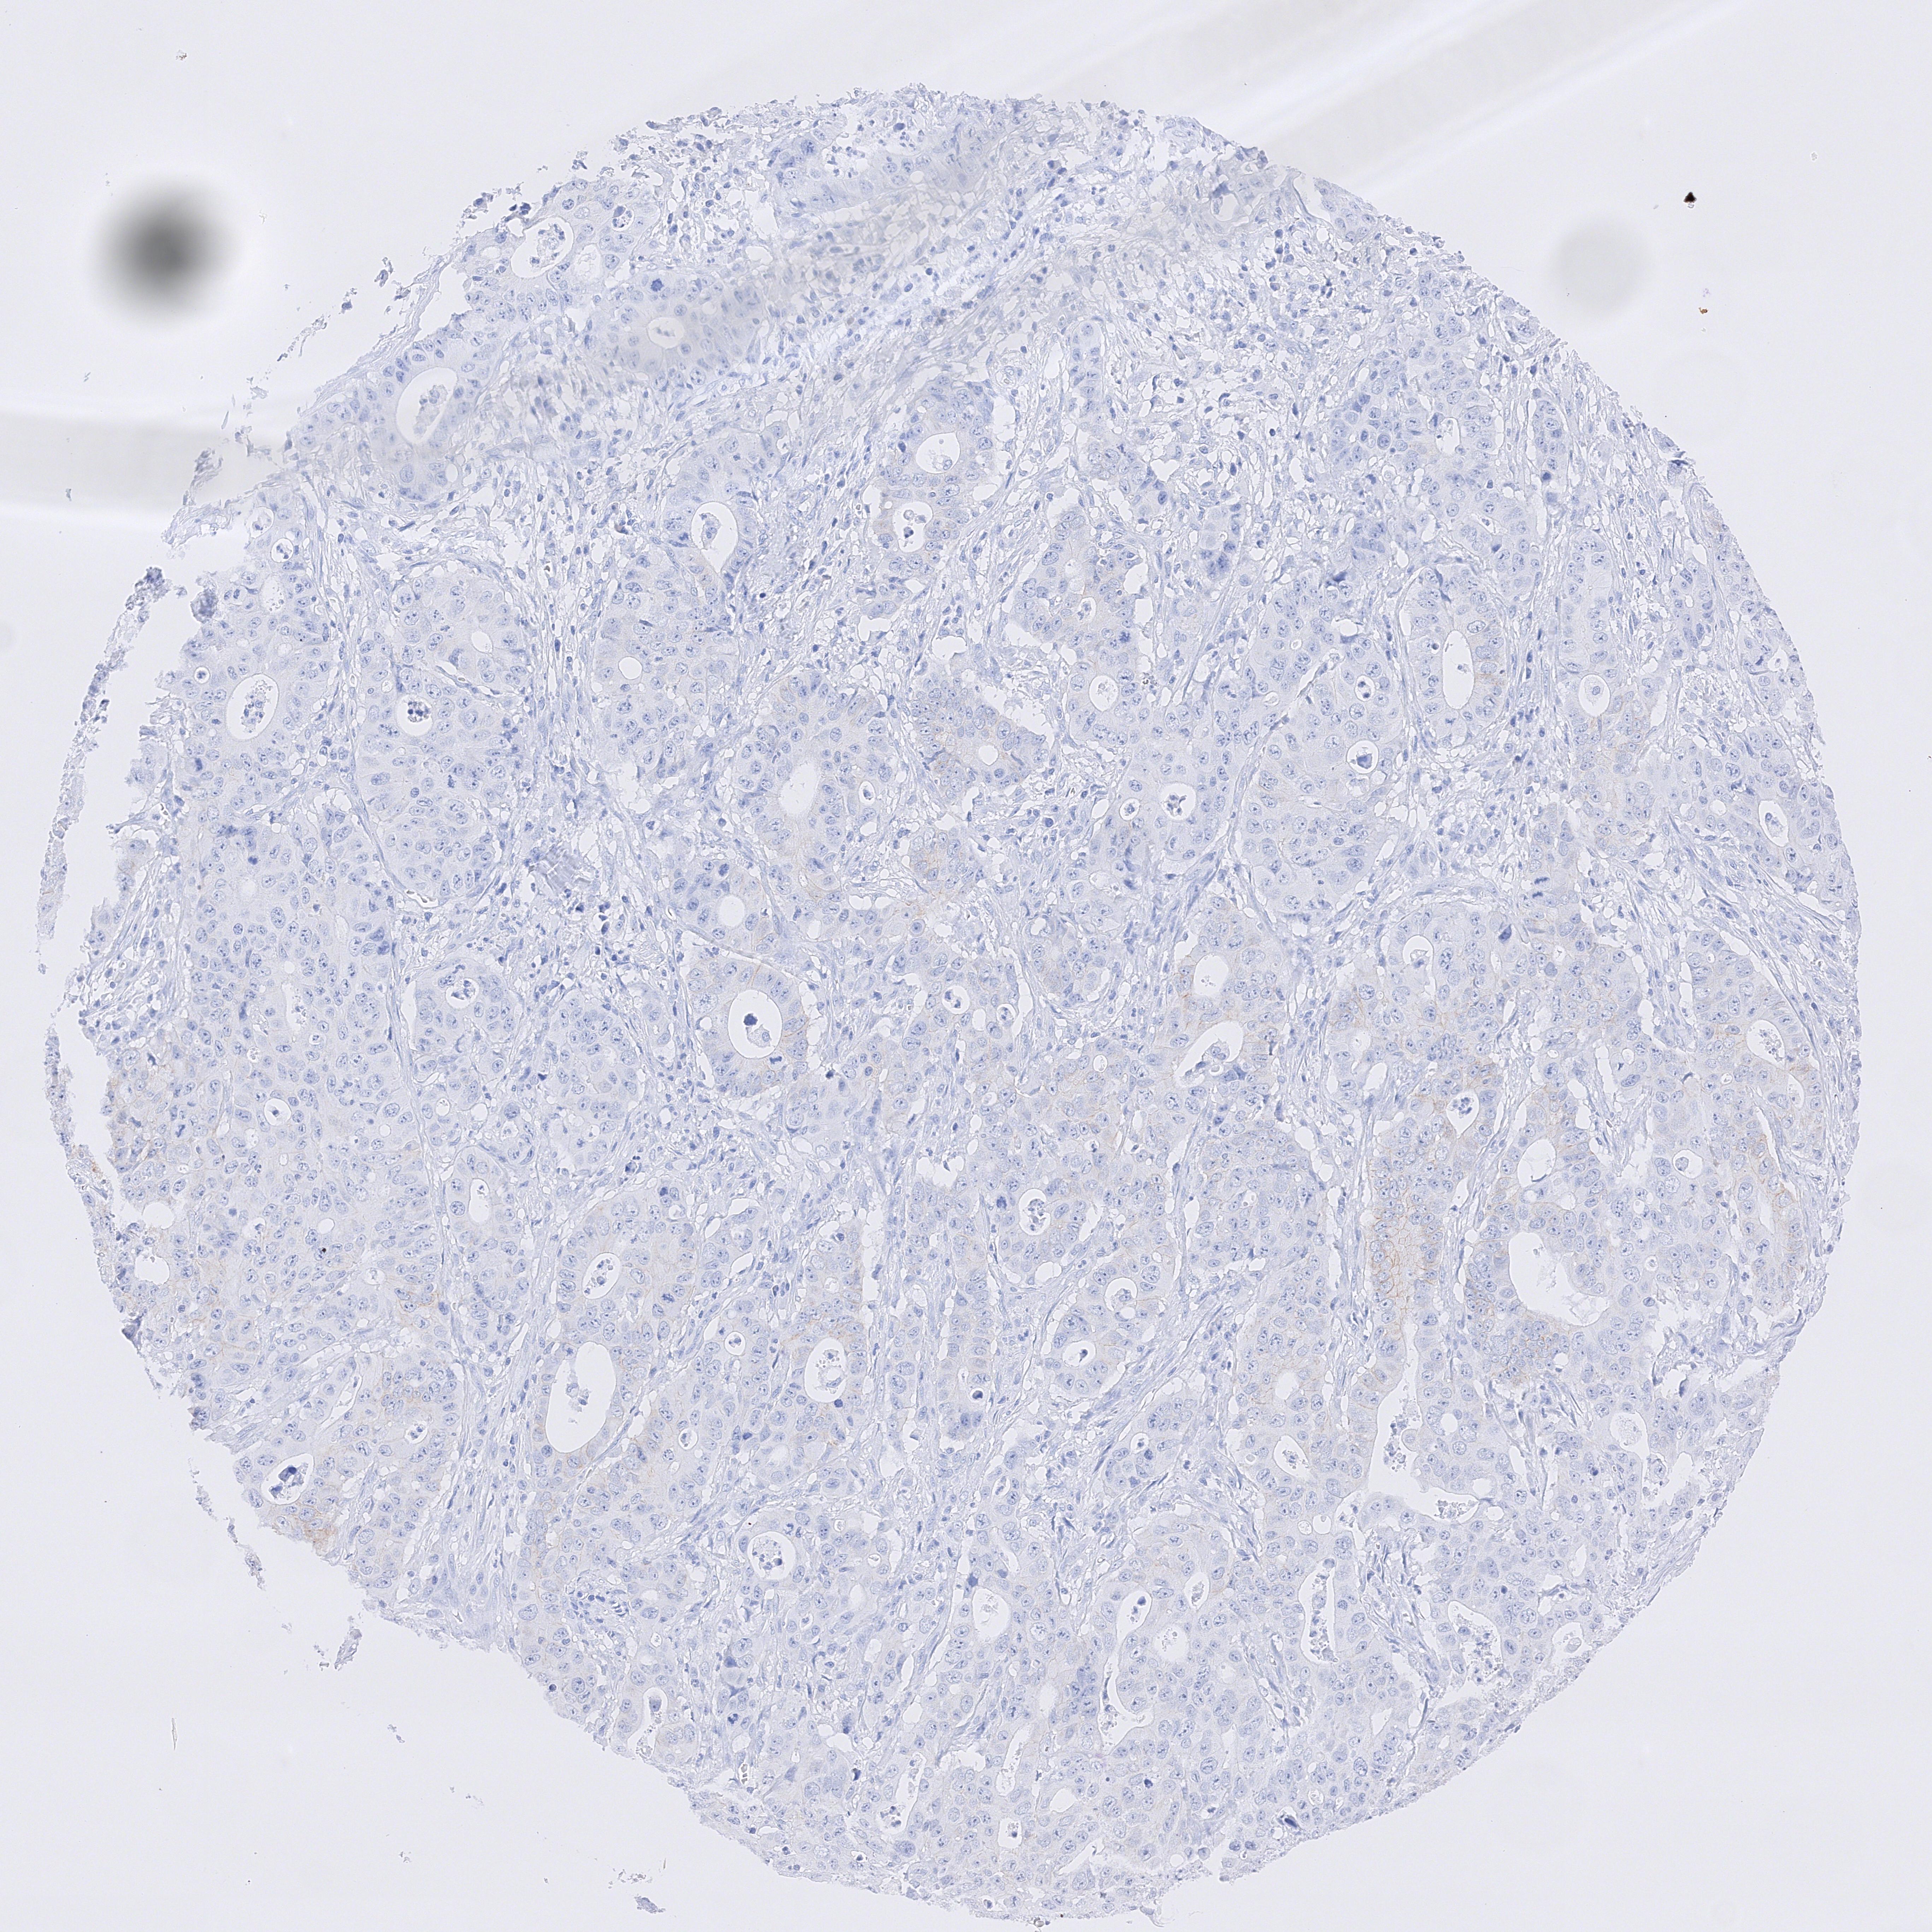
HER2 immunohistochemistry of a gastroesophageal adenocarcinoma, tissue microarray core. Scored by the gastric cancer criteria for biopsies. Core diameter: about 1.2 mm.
HER2 status: negative.